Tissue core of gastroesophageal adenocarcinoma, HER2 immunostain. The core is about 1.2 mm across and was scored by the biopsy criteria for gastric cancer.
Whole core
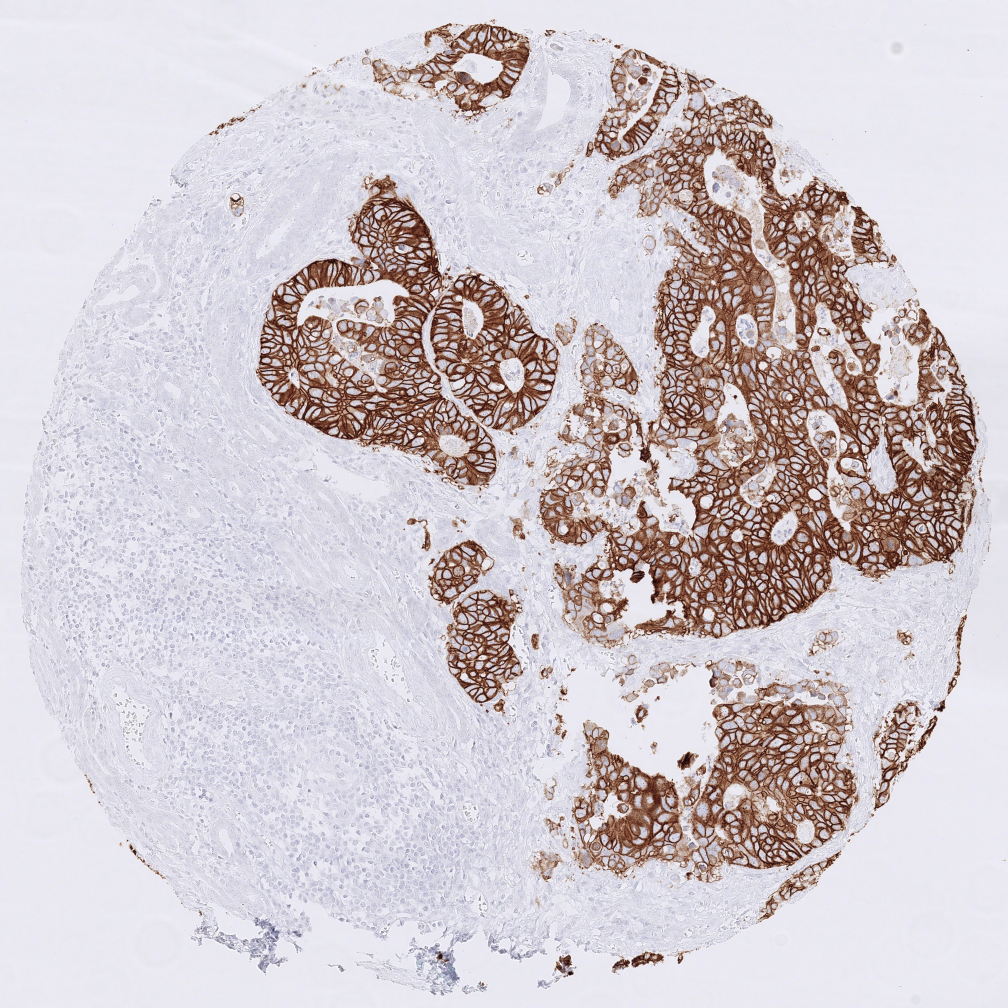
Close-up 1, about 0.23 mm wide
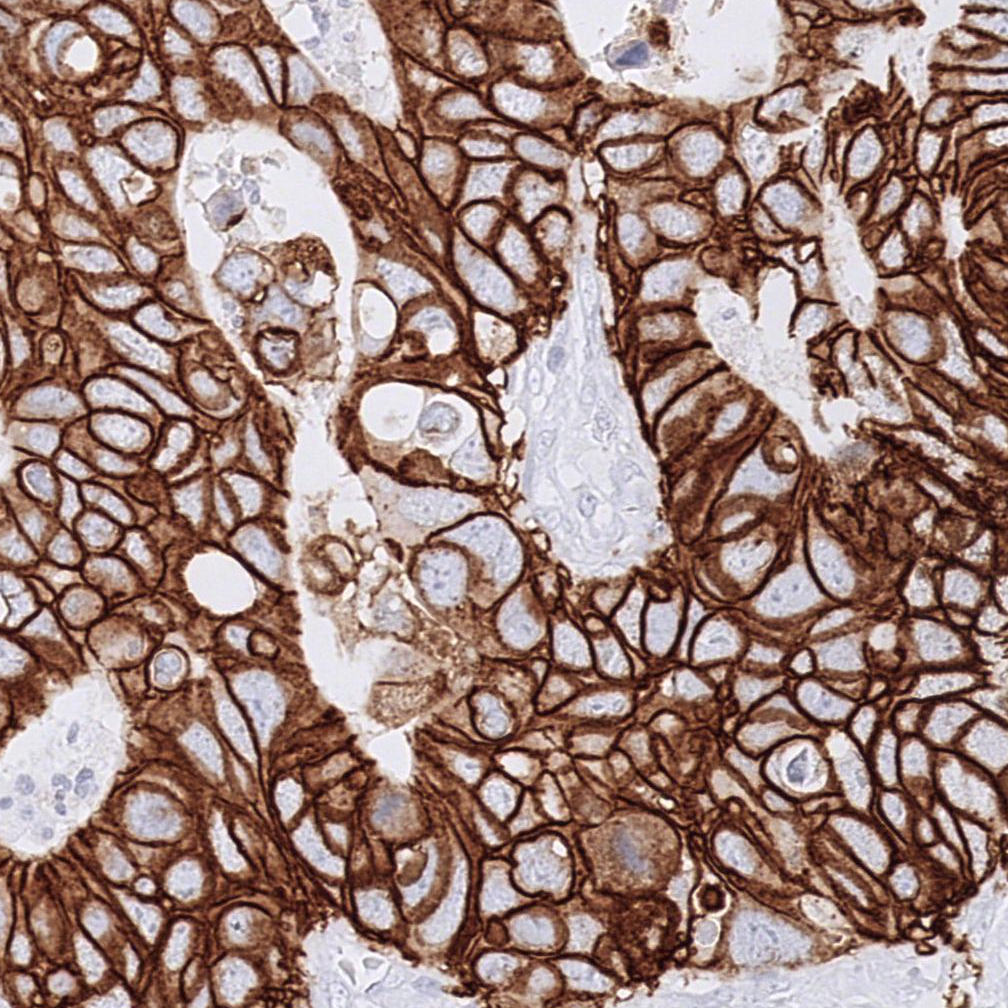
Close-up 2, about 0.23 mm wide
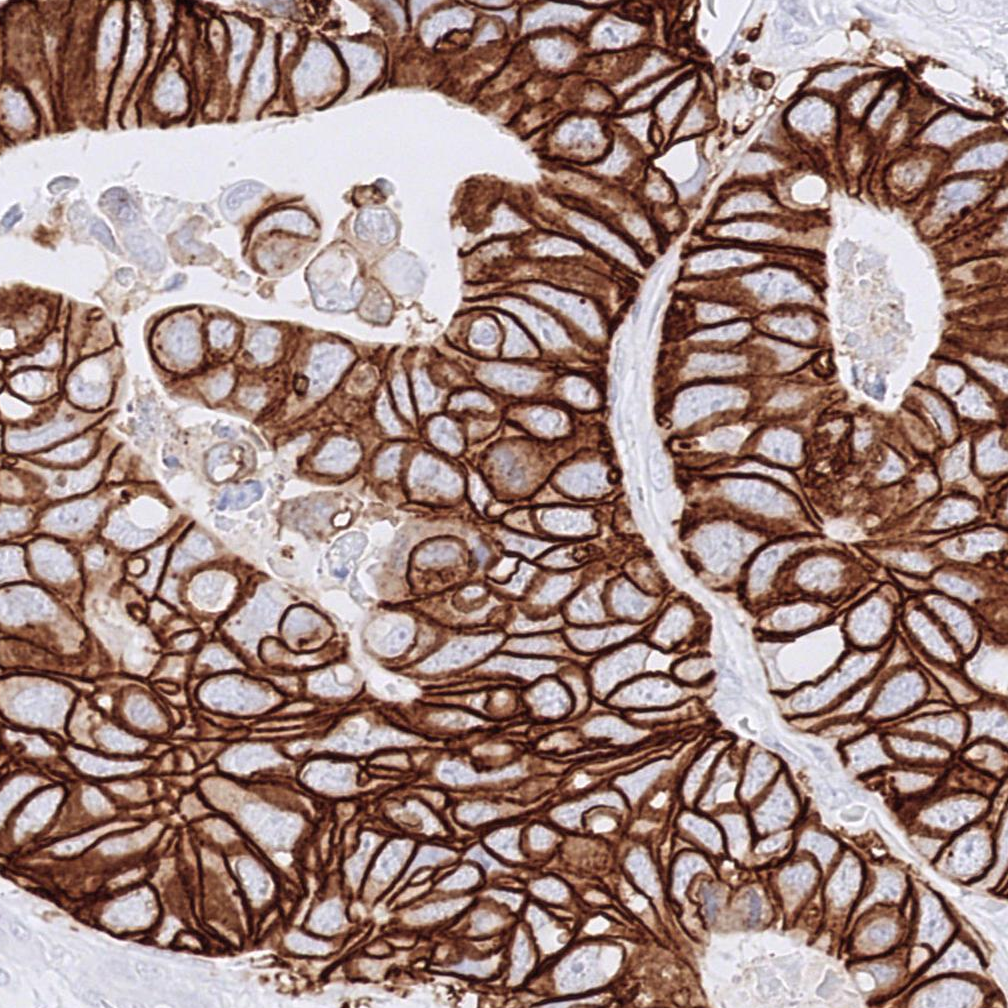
HER2 IHC score: 3+
Interpretation: positive